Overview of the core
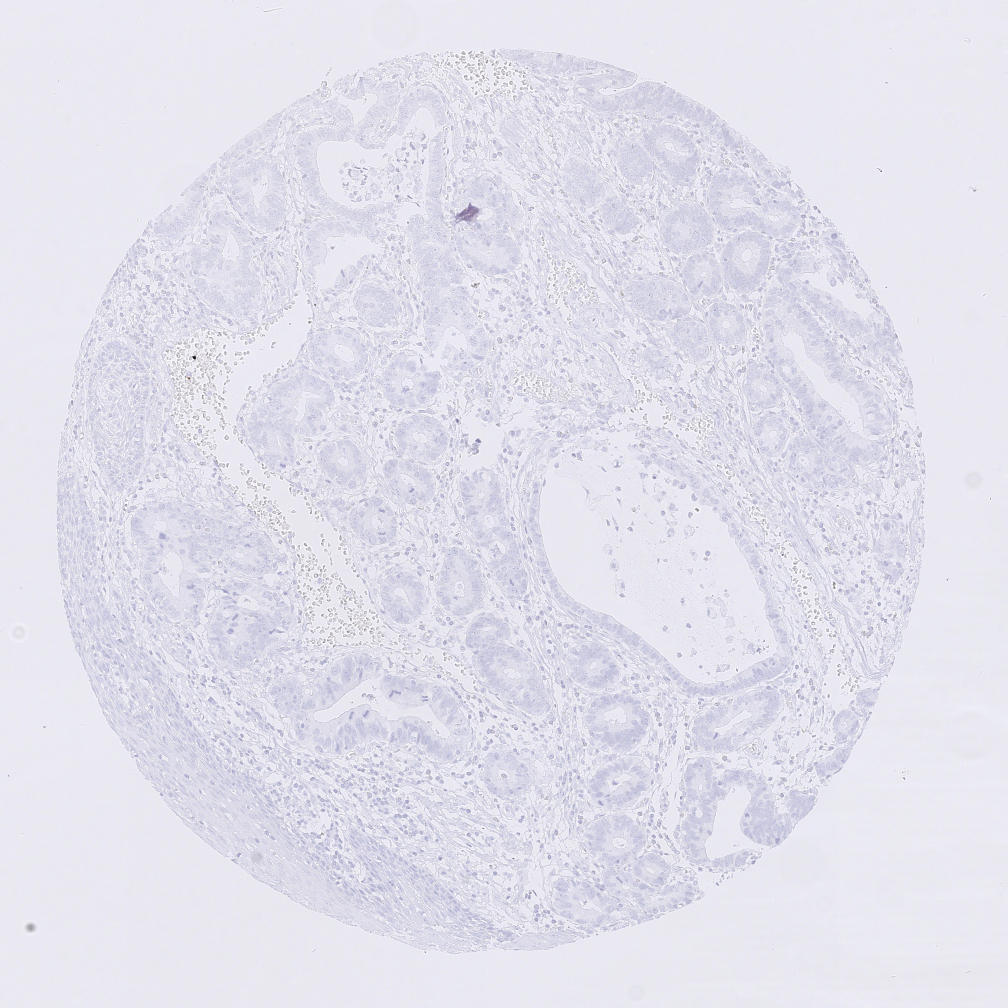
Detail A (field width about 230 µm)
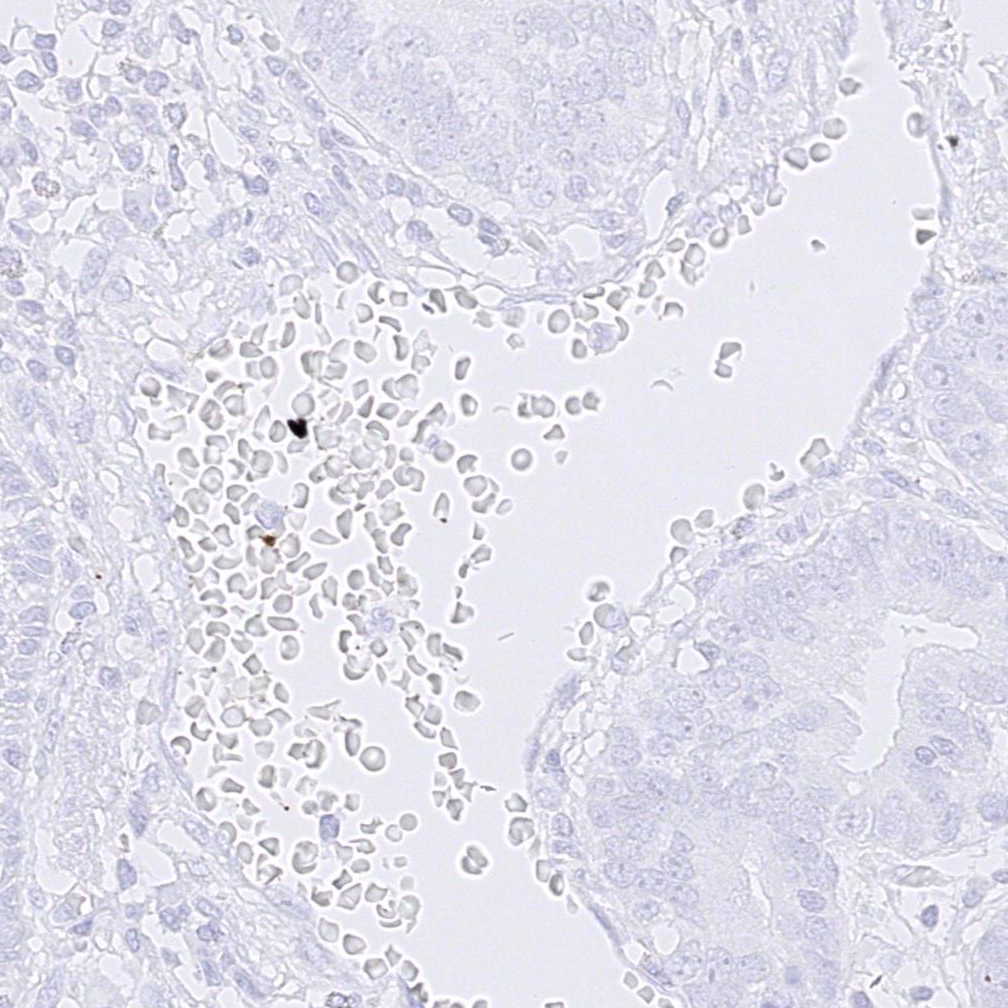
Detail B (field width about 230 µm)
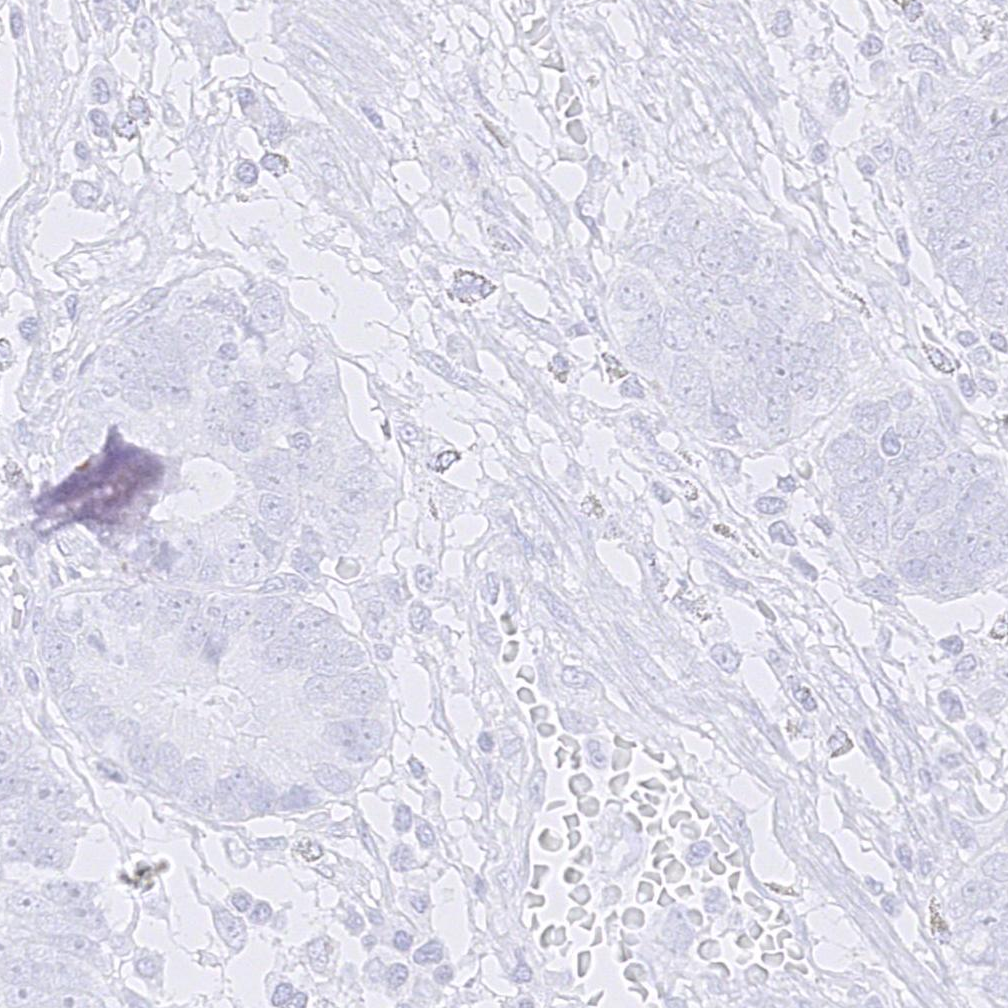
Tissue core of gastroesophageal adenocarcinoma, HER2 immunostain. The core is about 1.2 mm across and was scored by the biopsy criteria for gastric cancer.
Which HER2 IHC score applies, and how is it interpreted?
HER2 IHC score 0, defined as no membrane staining, or staining in fewer than 5 tumor cells. The result is negative.